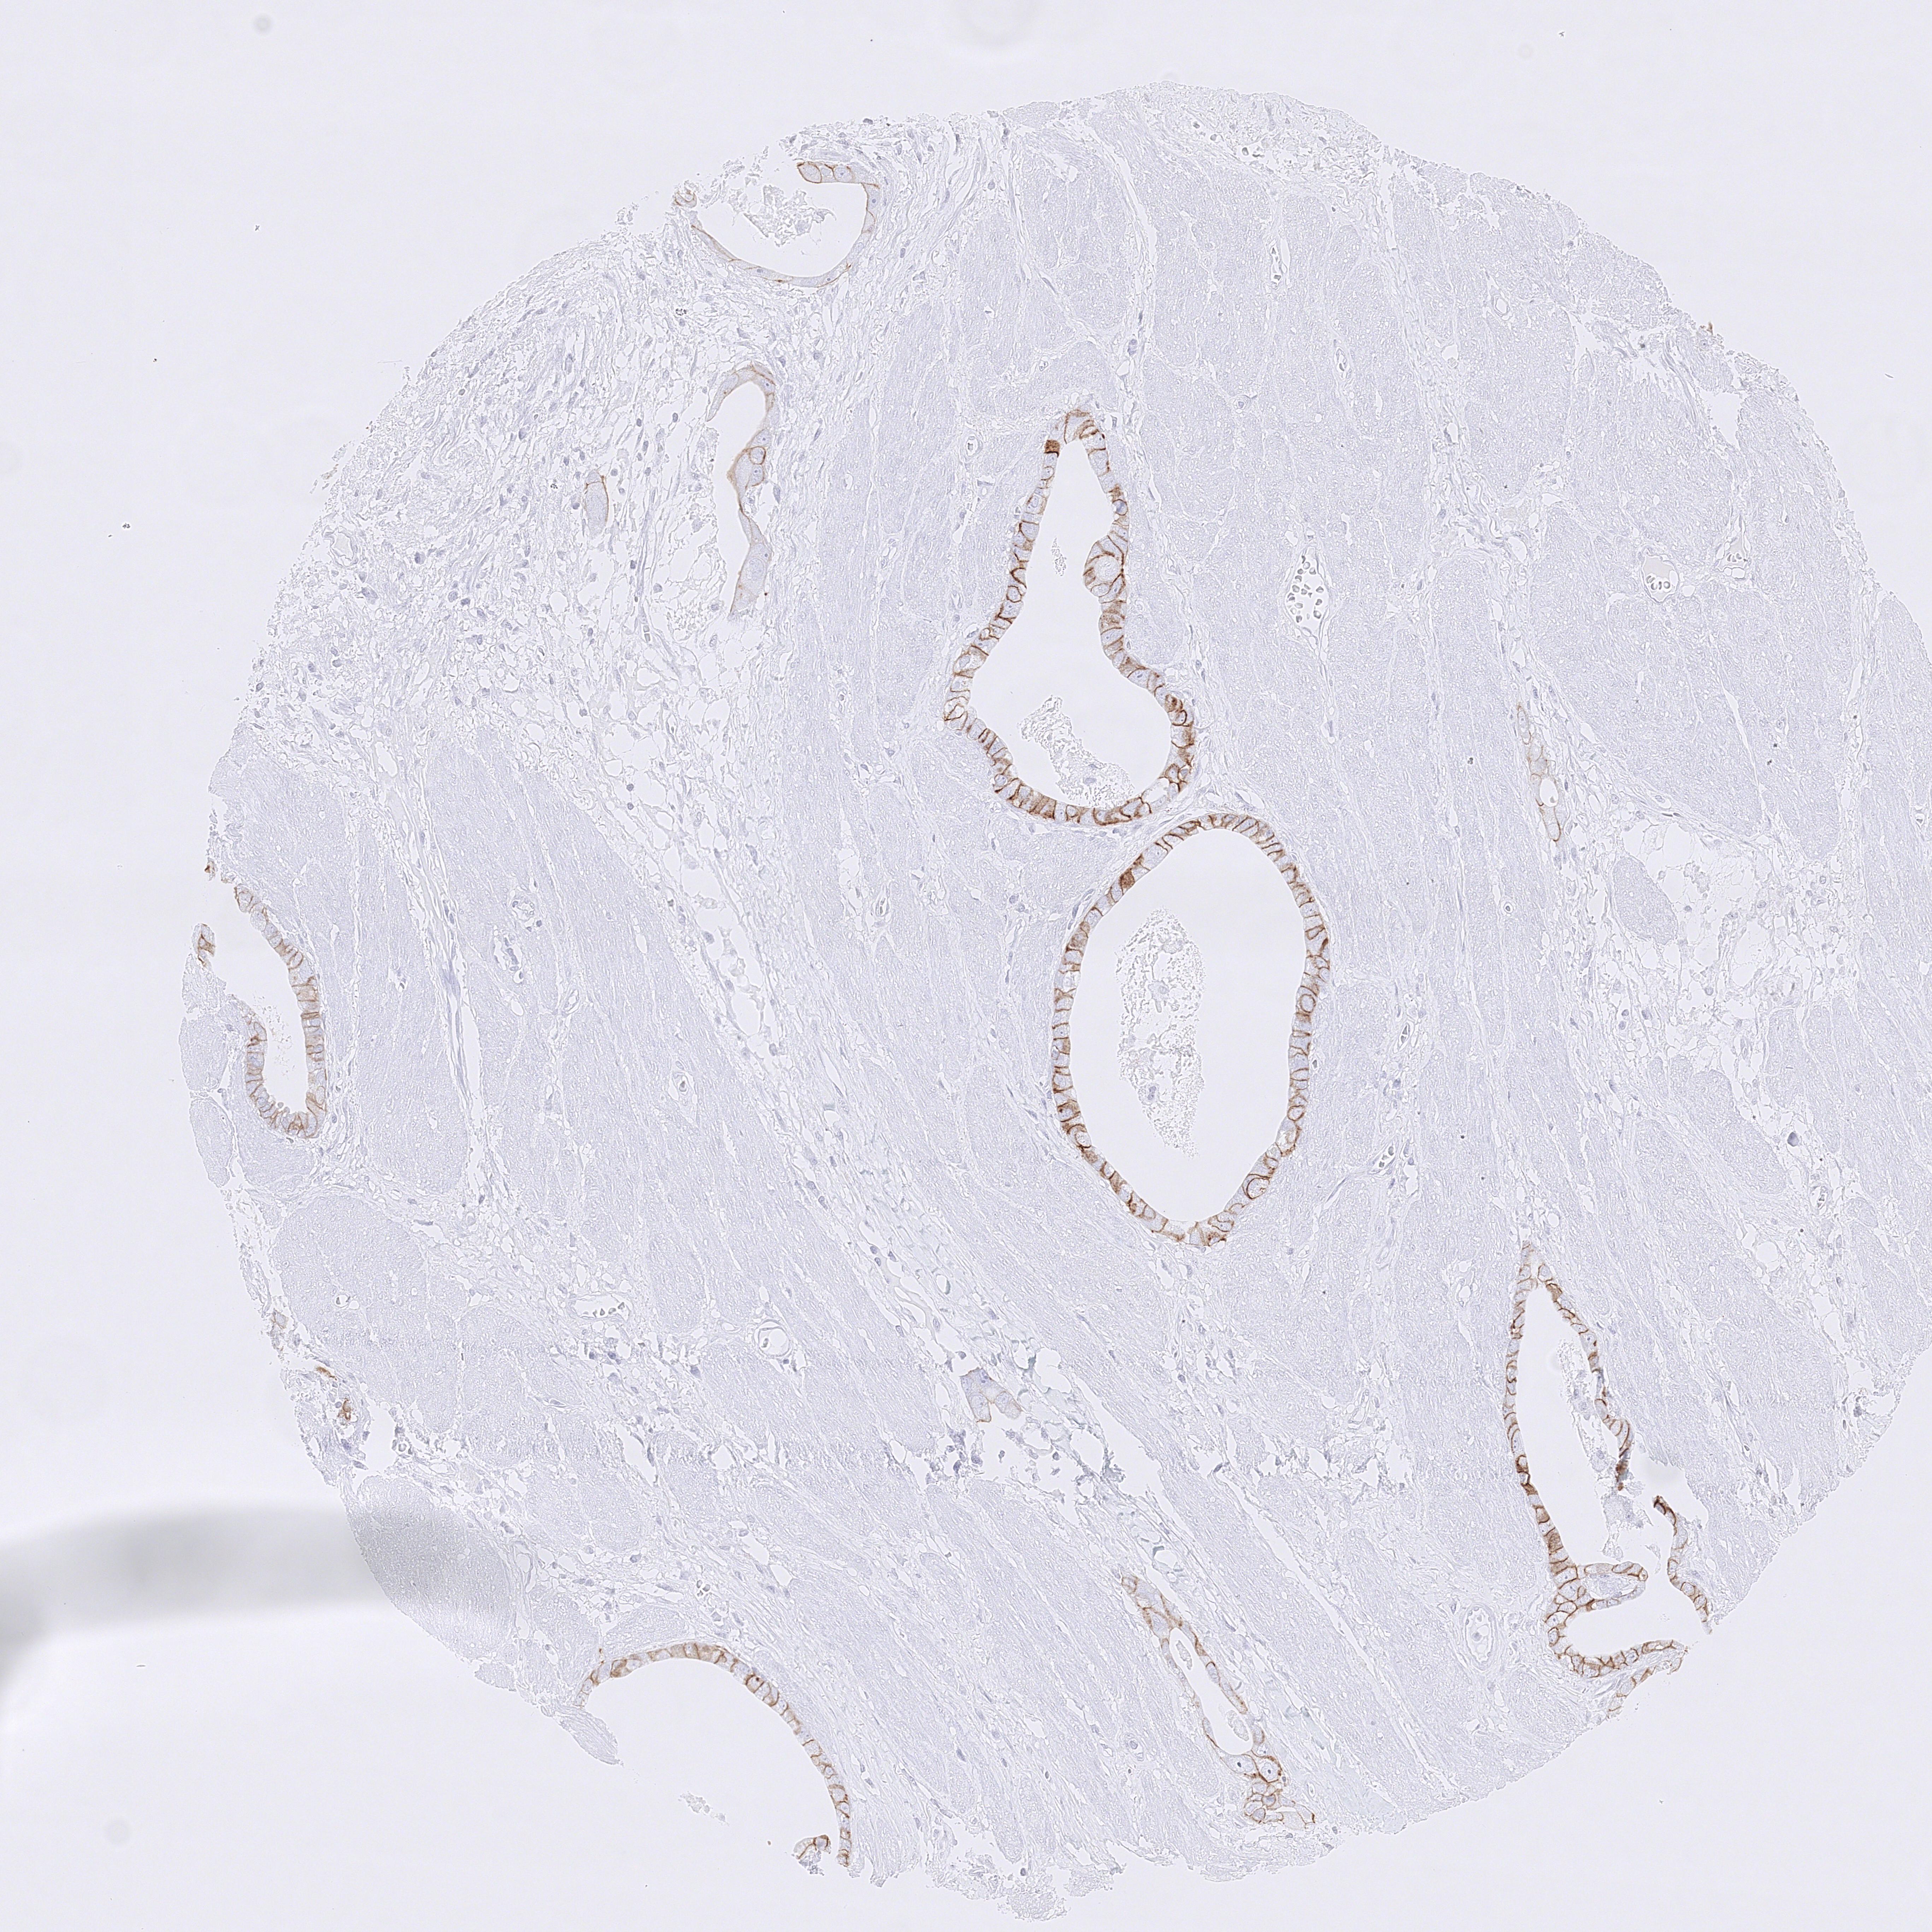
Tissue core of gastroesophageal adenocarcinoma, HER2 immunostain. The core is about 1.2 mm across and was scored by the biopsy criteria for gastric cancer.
HER2 IHC score: 2+
Interpretation: equivocal. In situ hybridization is needed.
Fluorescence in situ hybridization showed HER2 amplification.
IHC 2+ with this result gives a final HER2 status of positive.